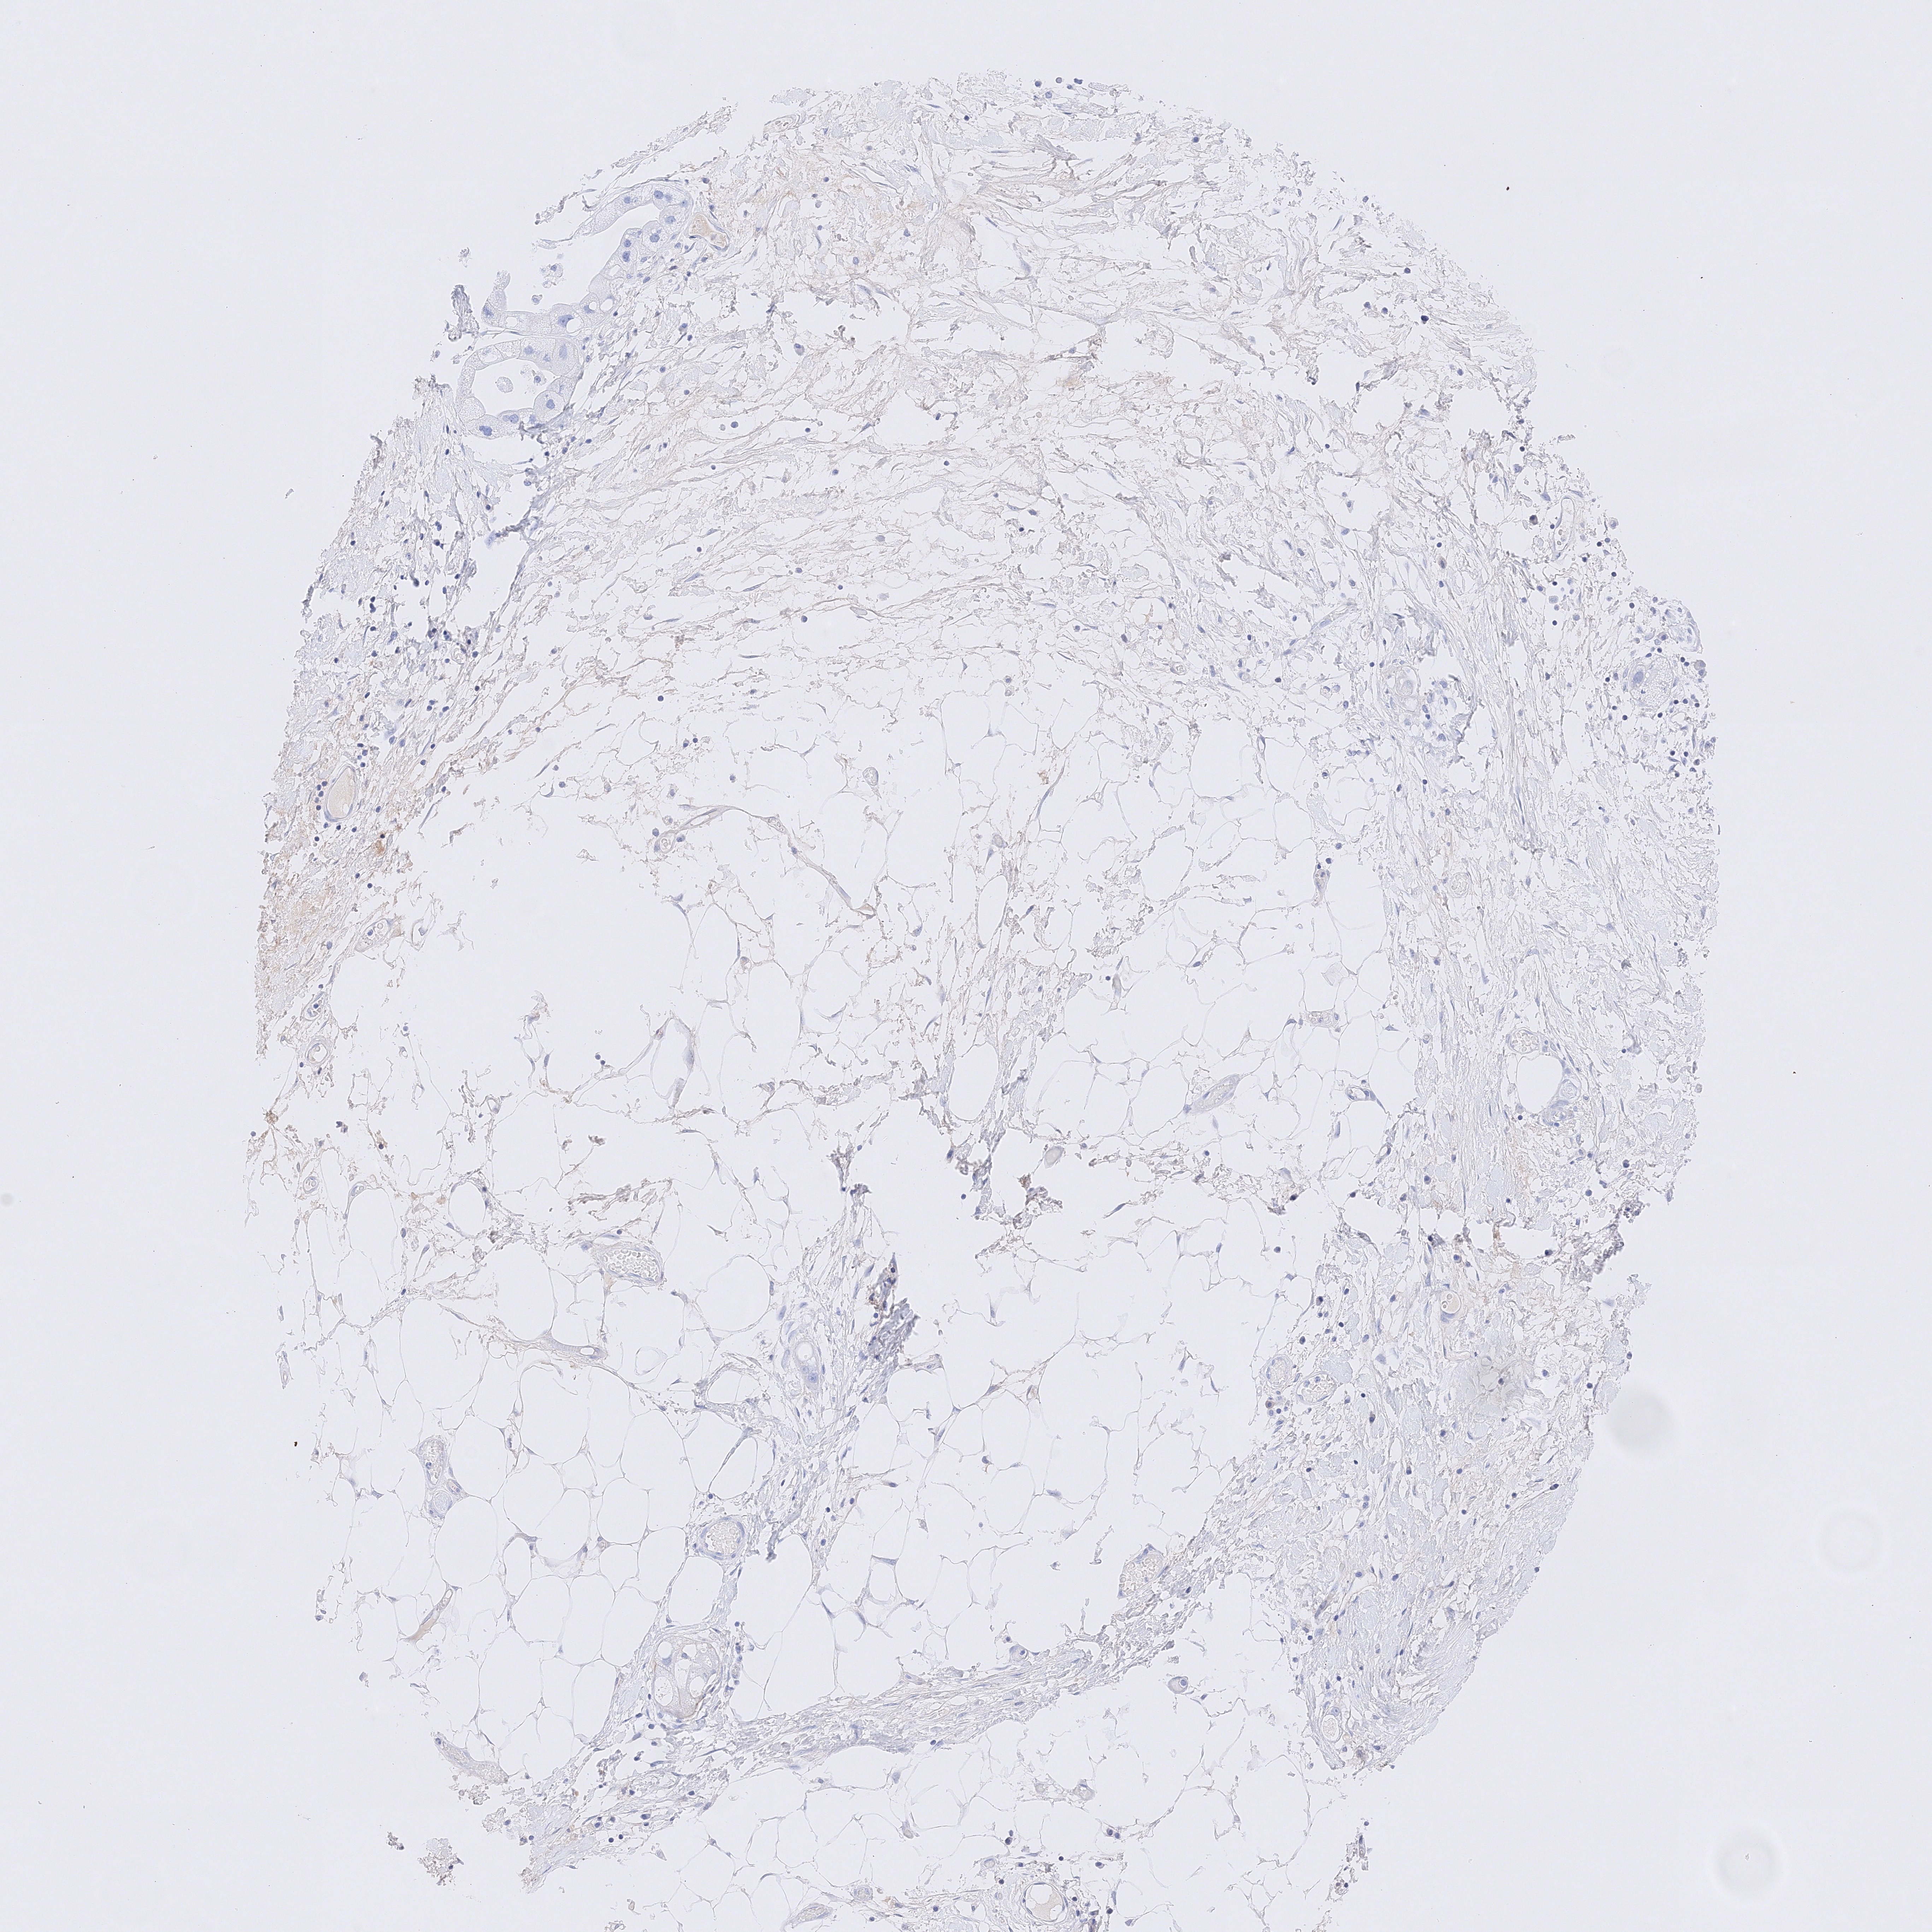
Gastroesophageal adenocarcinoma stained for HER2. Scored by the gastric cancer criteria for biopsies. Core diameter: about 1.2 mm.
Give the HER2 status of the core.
This core's HER2 status is negative.